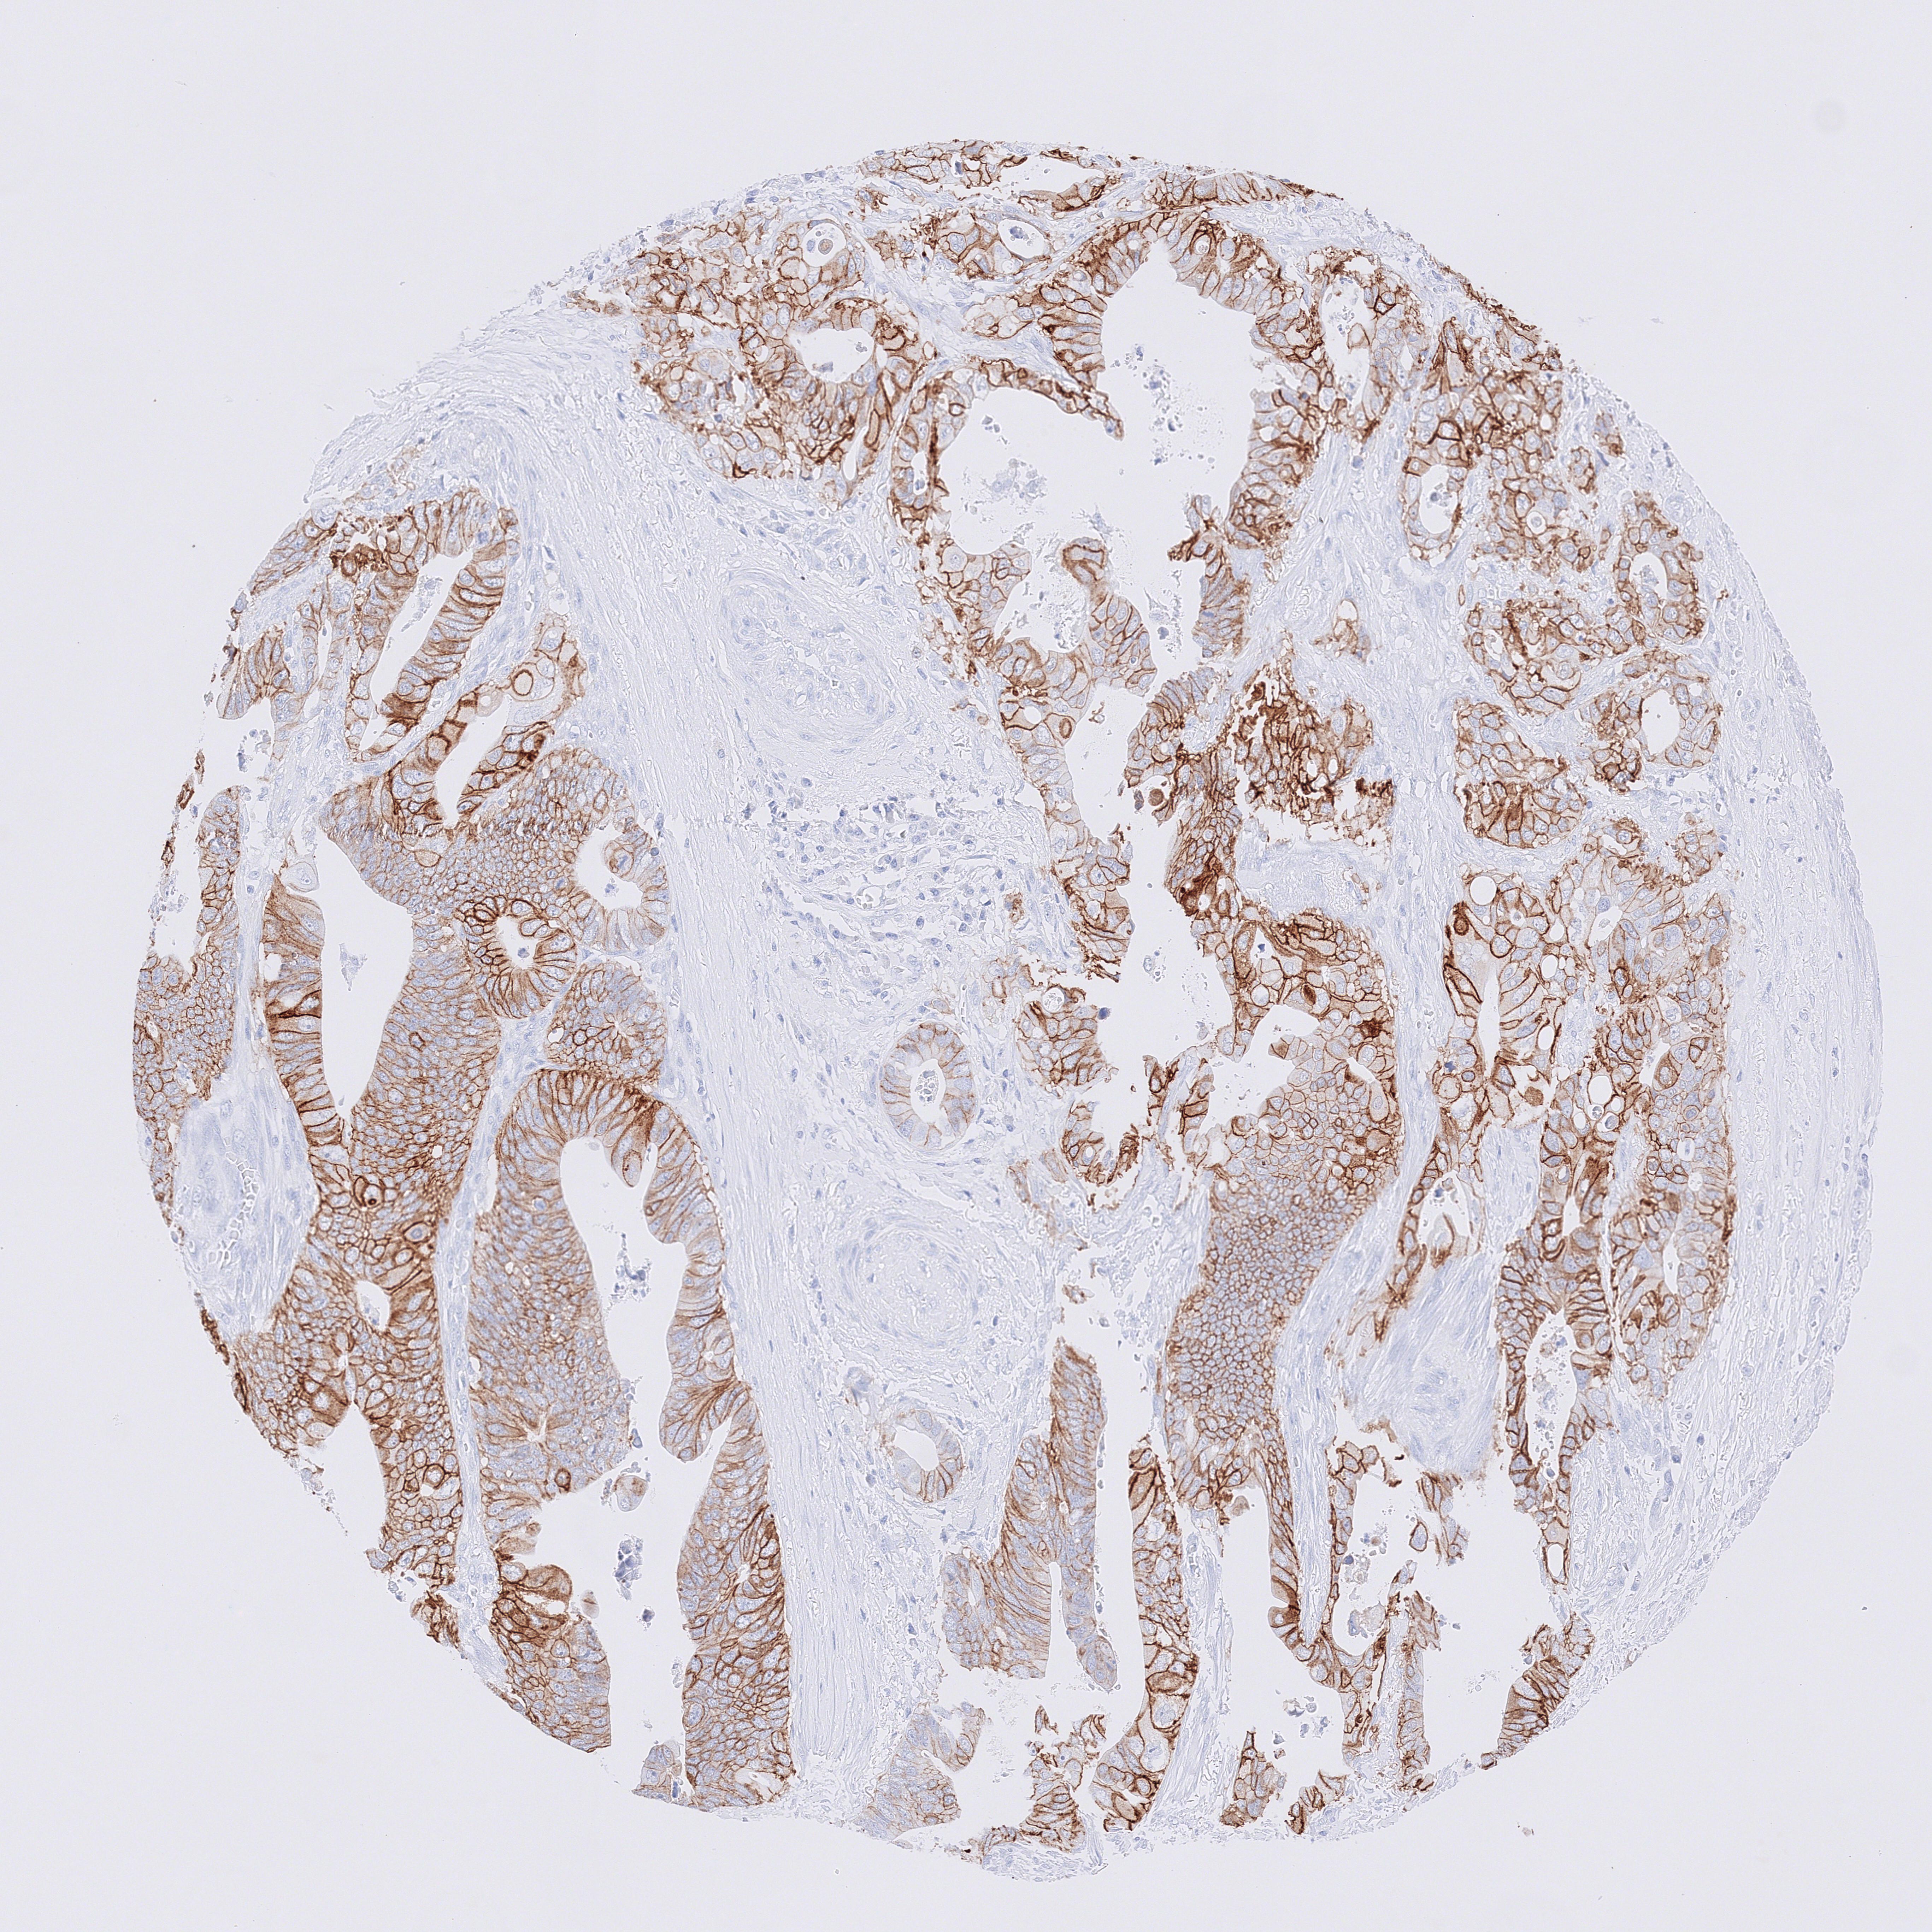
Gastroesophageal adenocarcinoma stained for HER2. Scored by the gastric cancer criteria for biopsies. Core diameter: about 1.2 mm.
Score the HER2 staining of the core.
HER2 score 3+, positive.